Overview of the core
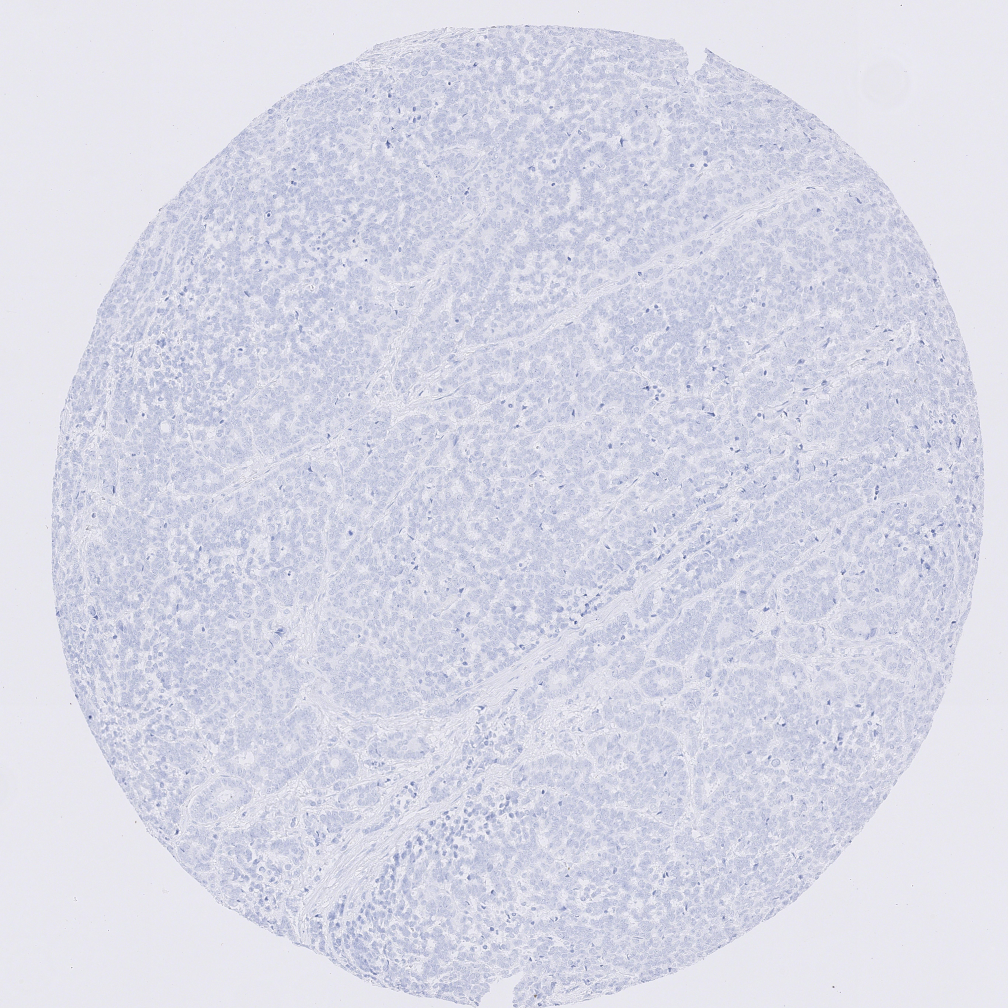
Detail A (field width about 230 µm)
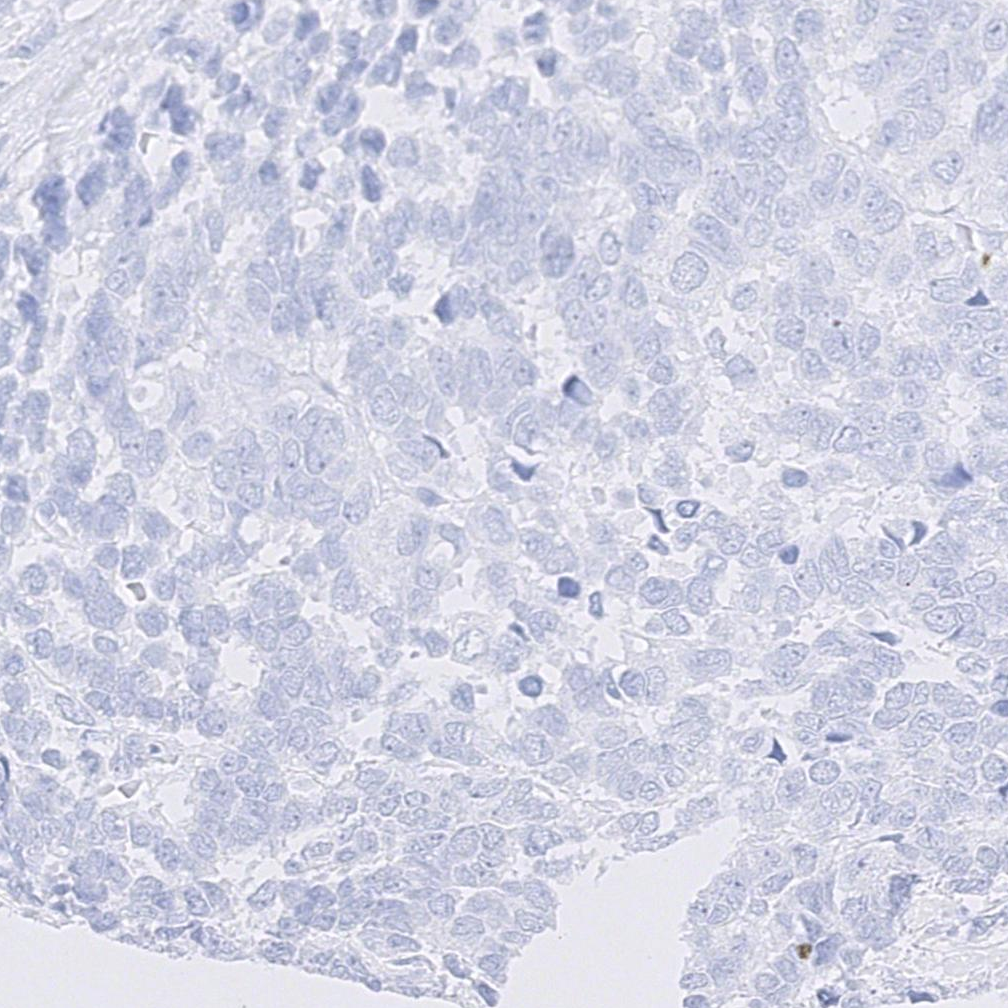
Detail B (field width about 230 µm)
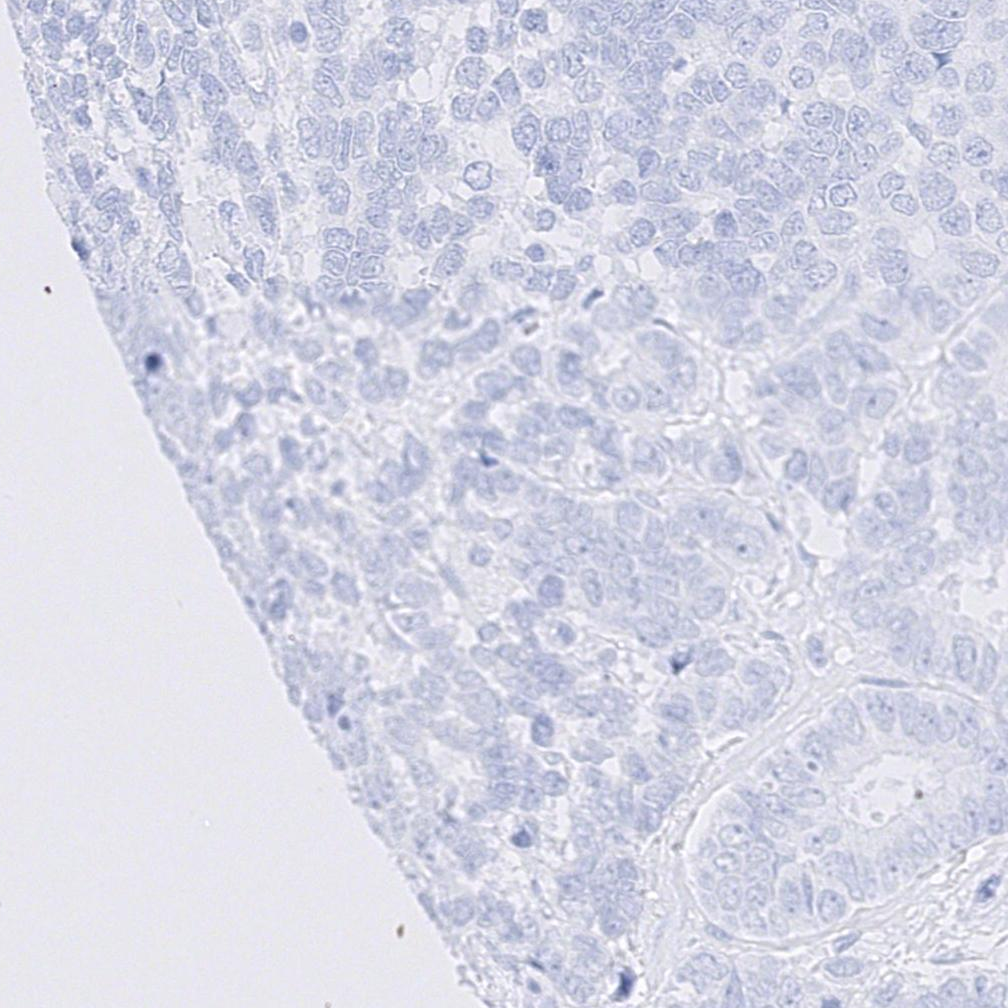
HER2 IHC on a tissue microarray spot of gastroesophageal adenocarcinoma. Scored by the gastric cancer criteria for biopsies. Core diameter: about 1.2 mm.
IHC score: 0 (negative).